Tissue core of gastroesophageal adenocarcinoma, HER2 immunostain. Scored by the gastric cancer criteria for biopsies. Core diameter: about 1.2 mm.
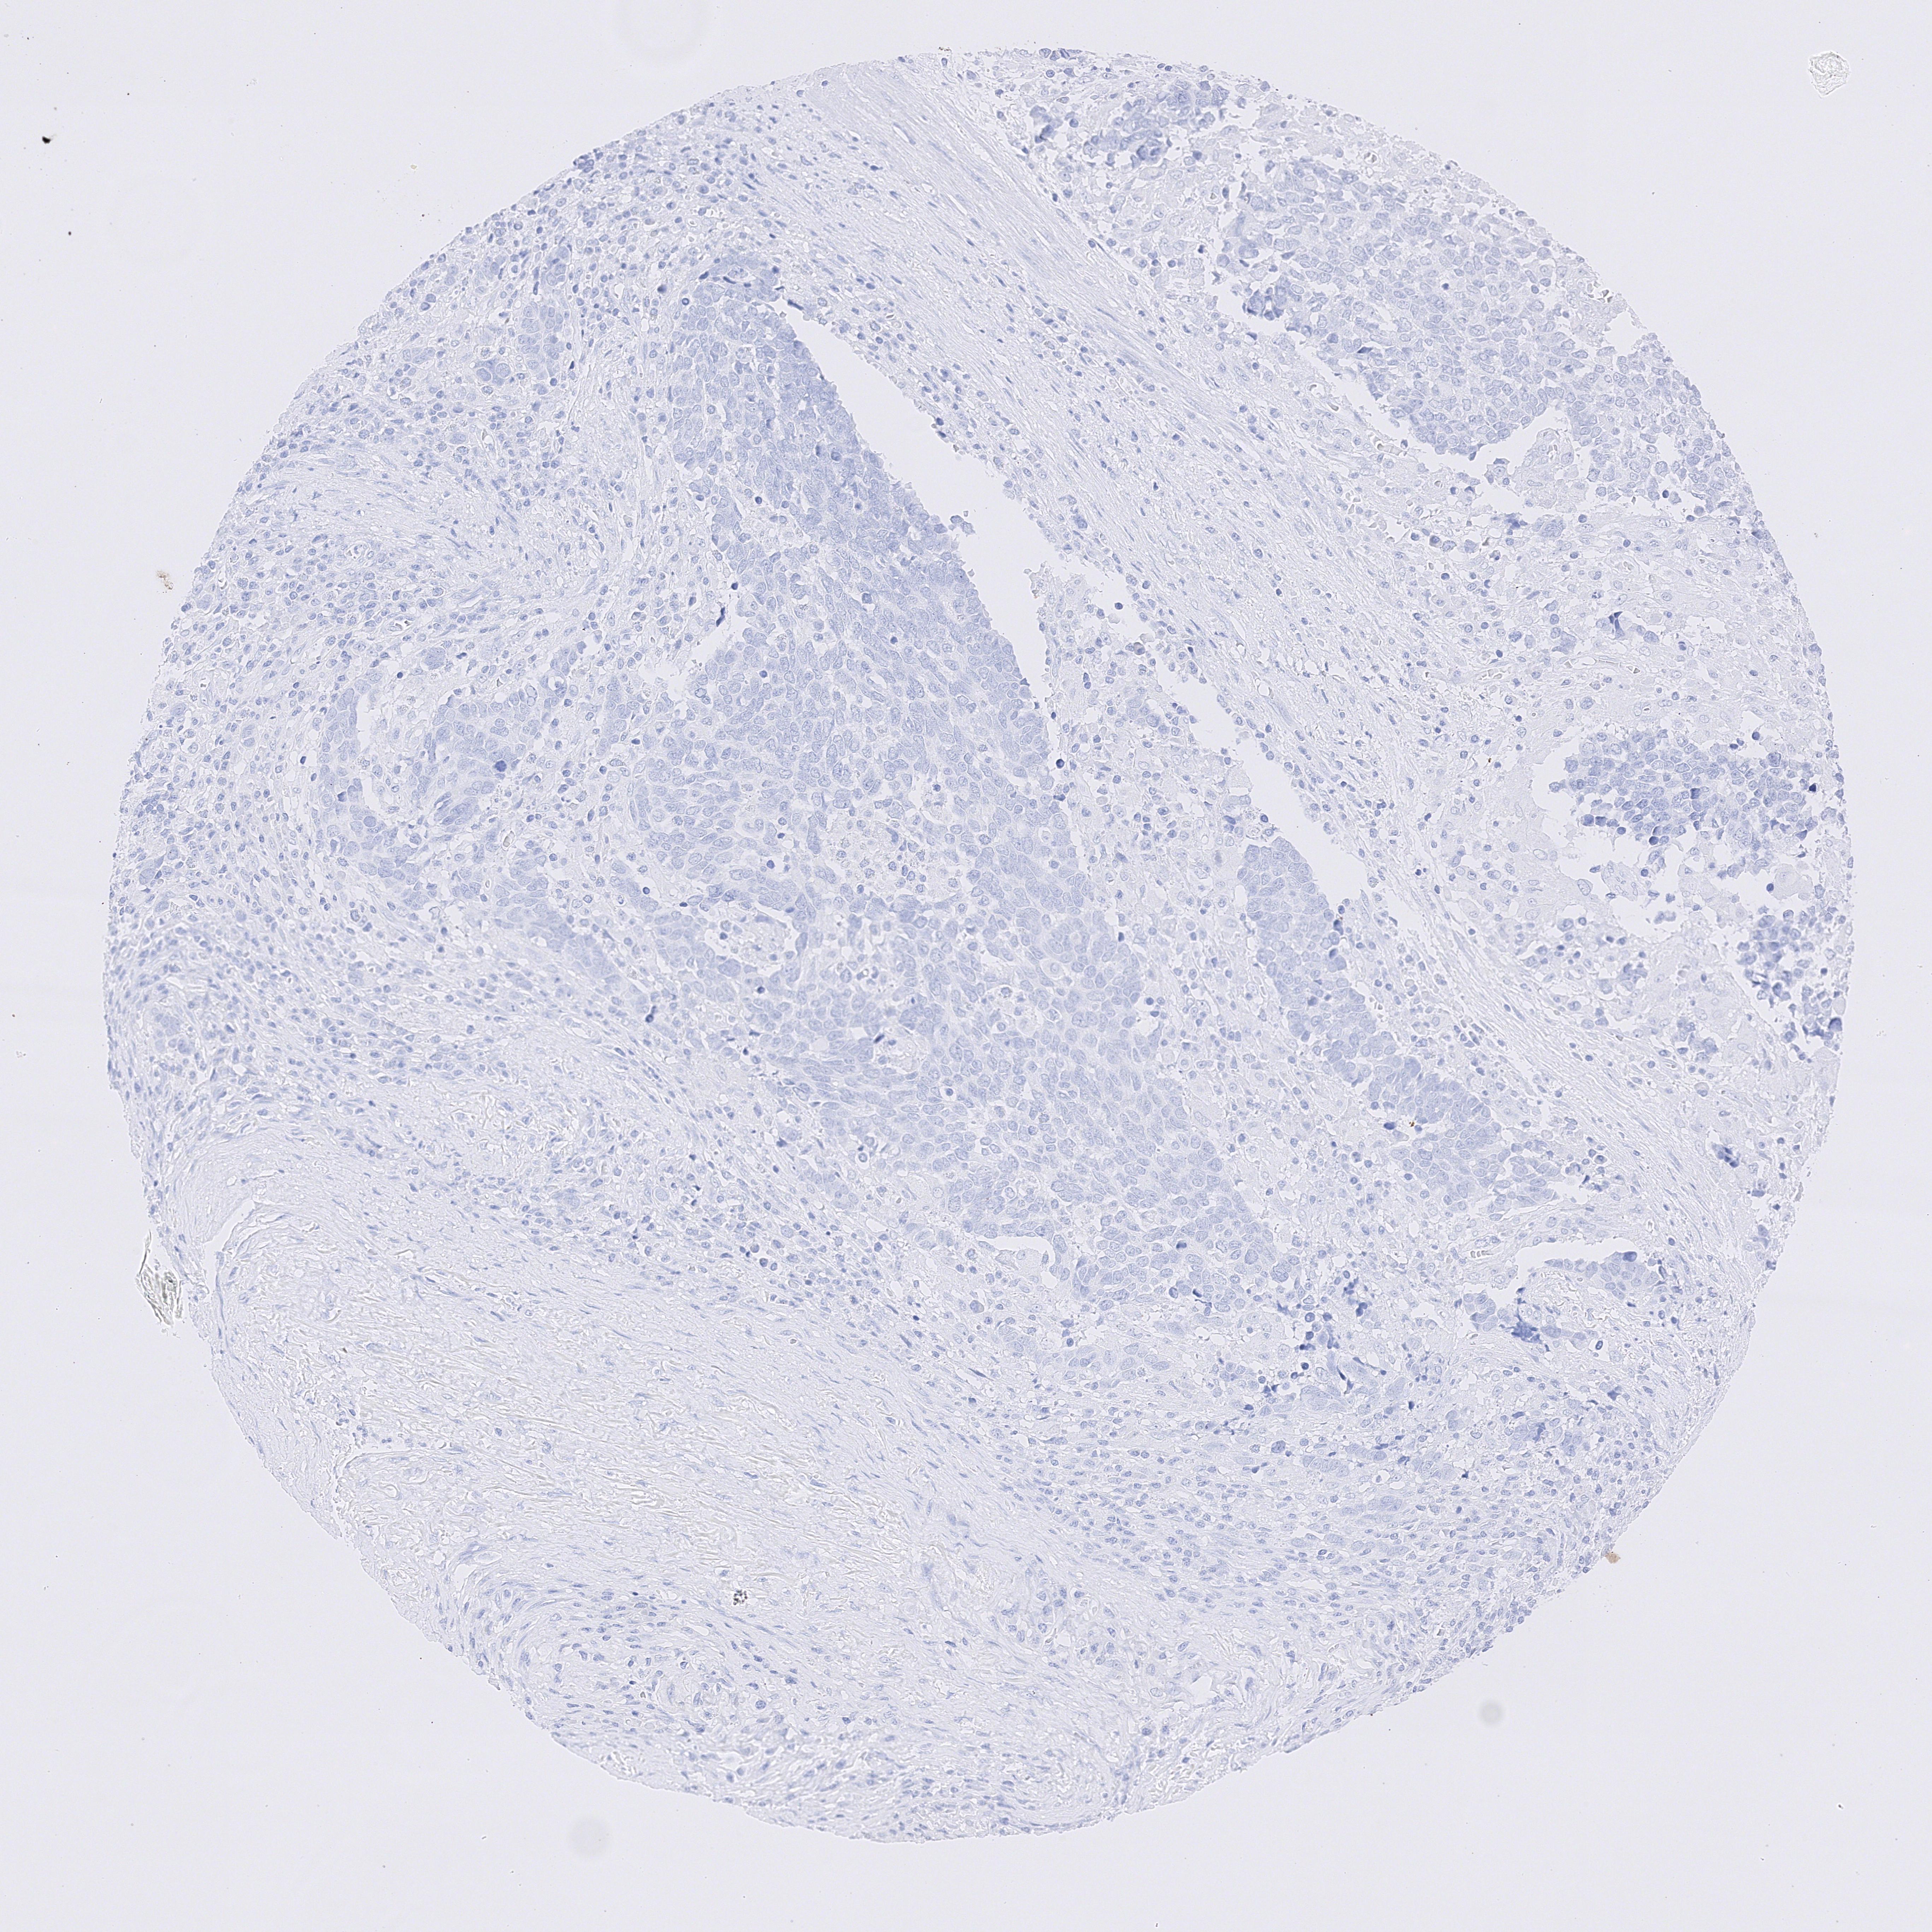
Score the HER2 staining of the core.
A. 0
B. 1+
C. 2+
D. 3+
A. 0